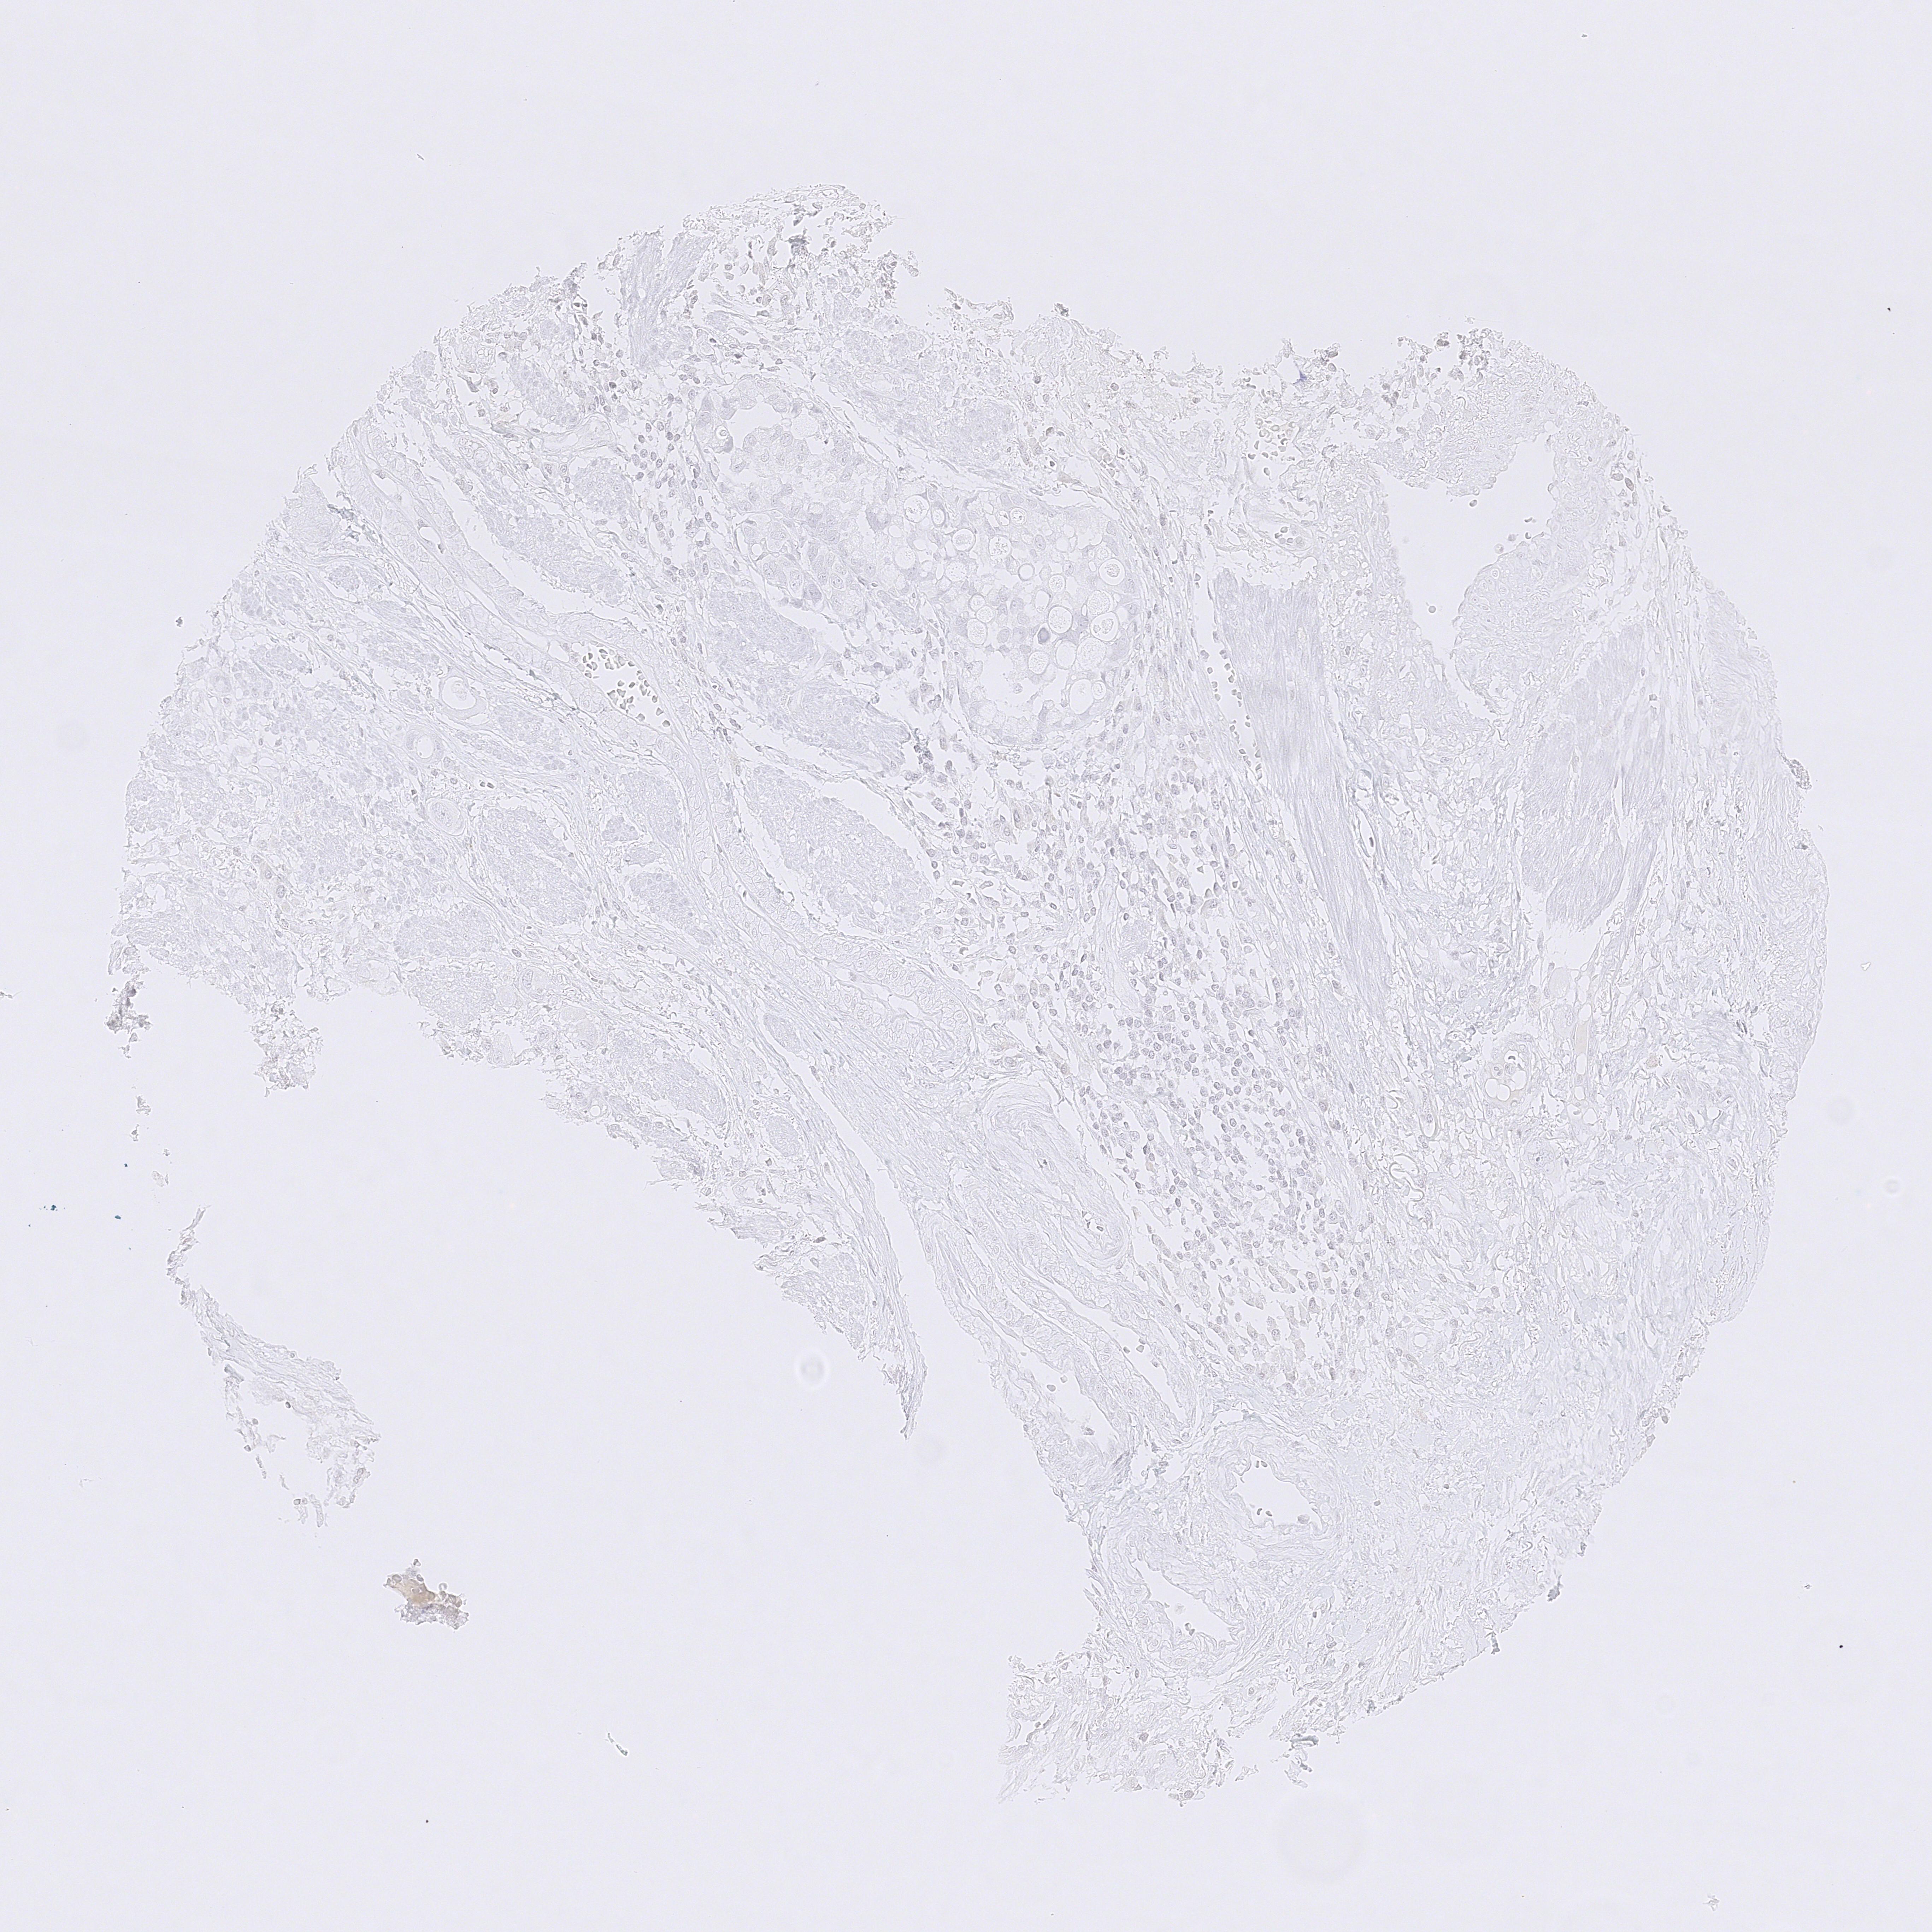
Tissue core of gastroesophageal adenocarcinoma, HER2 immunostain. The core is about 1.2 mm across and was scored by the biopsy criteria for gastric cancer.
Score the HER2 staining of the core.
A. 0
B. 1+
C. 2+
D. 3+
A. 0